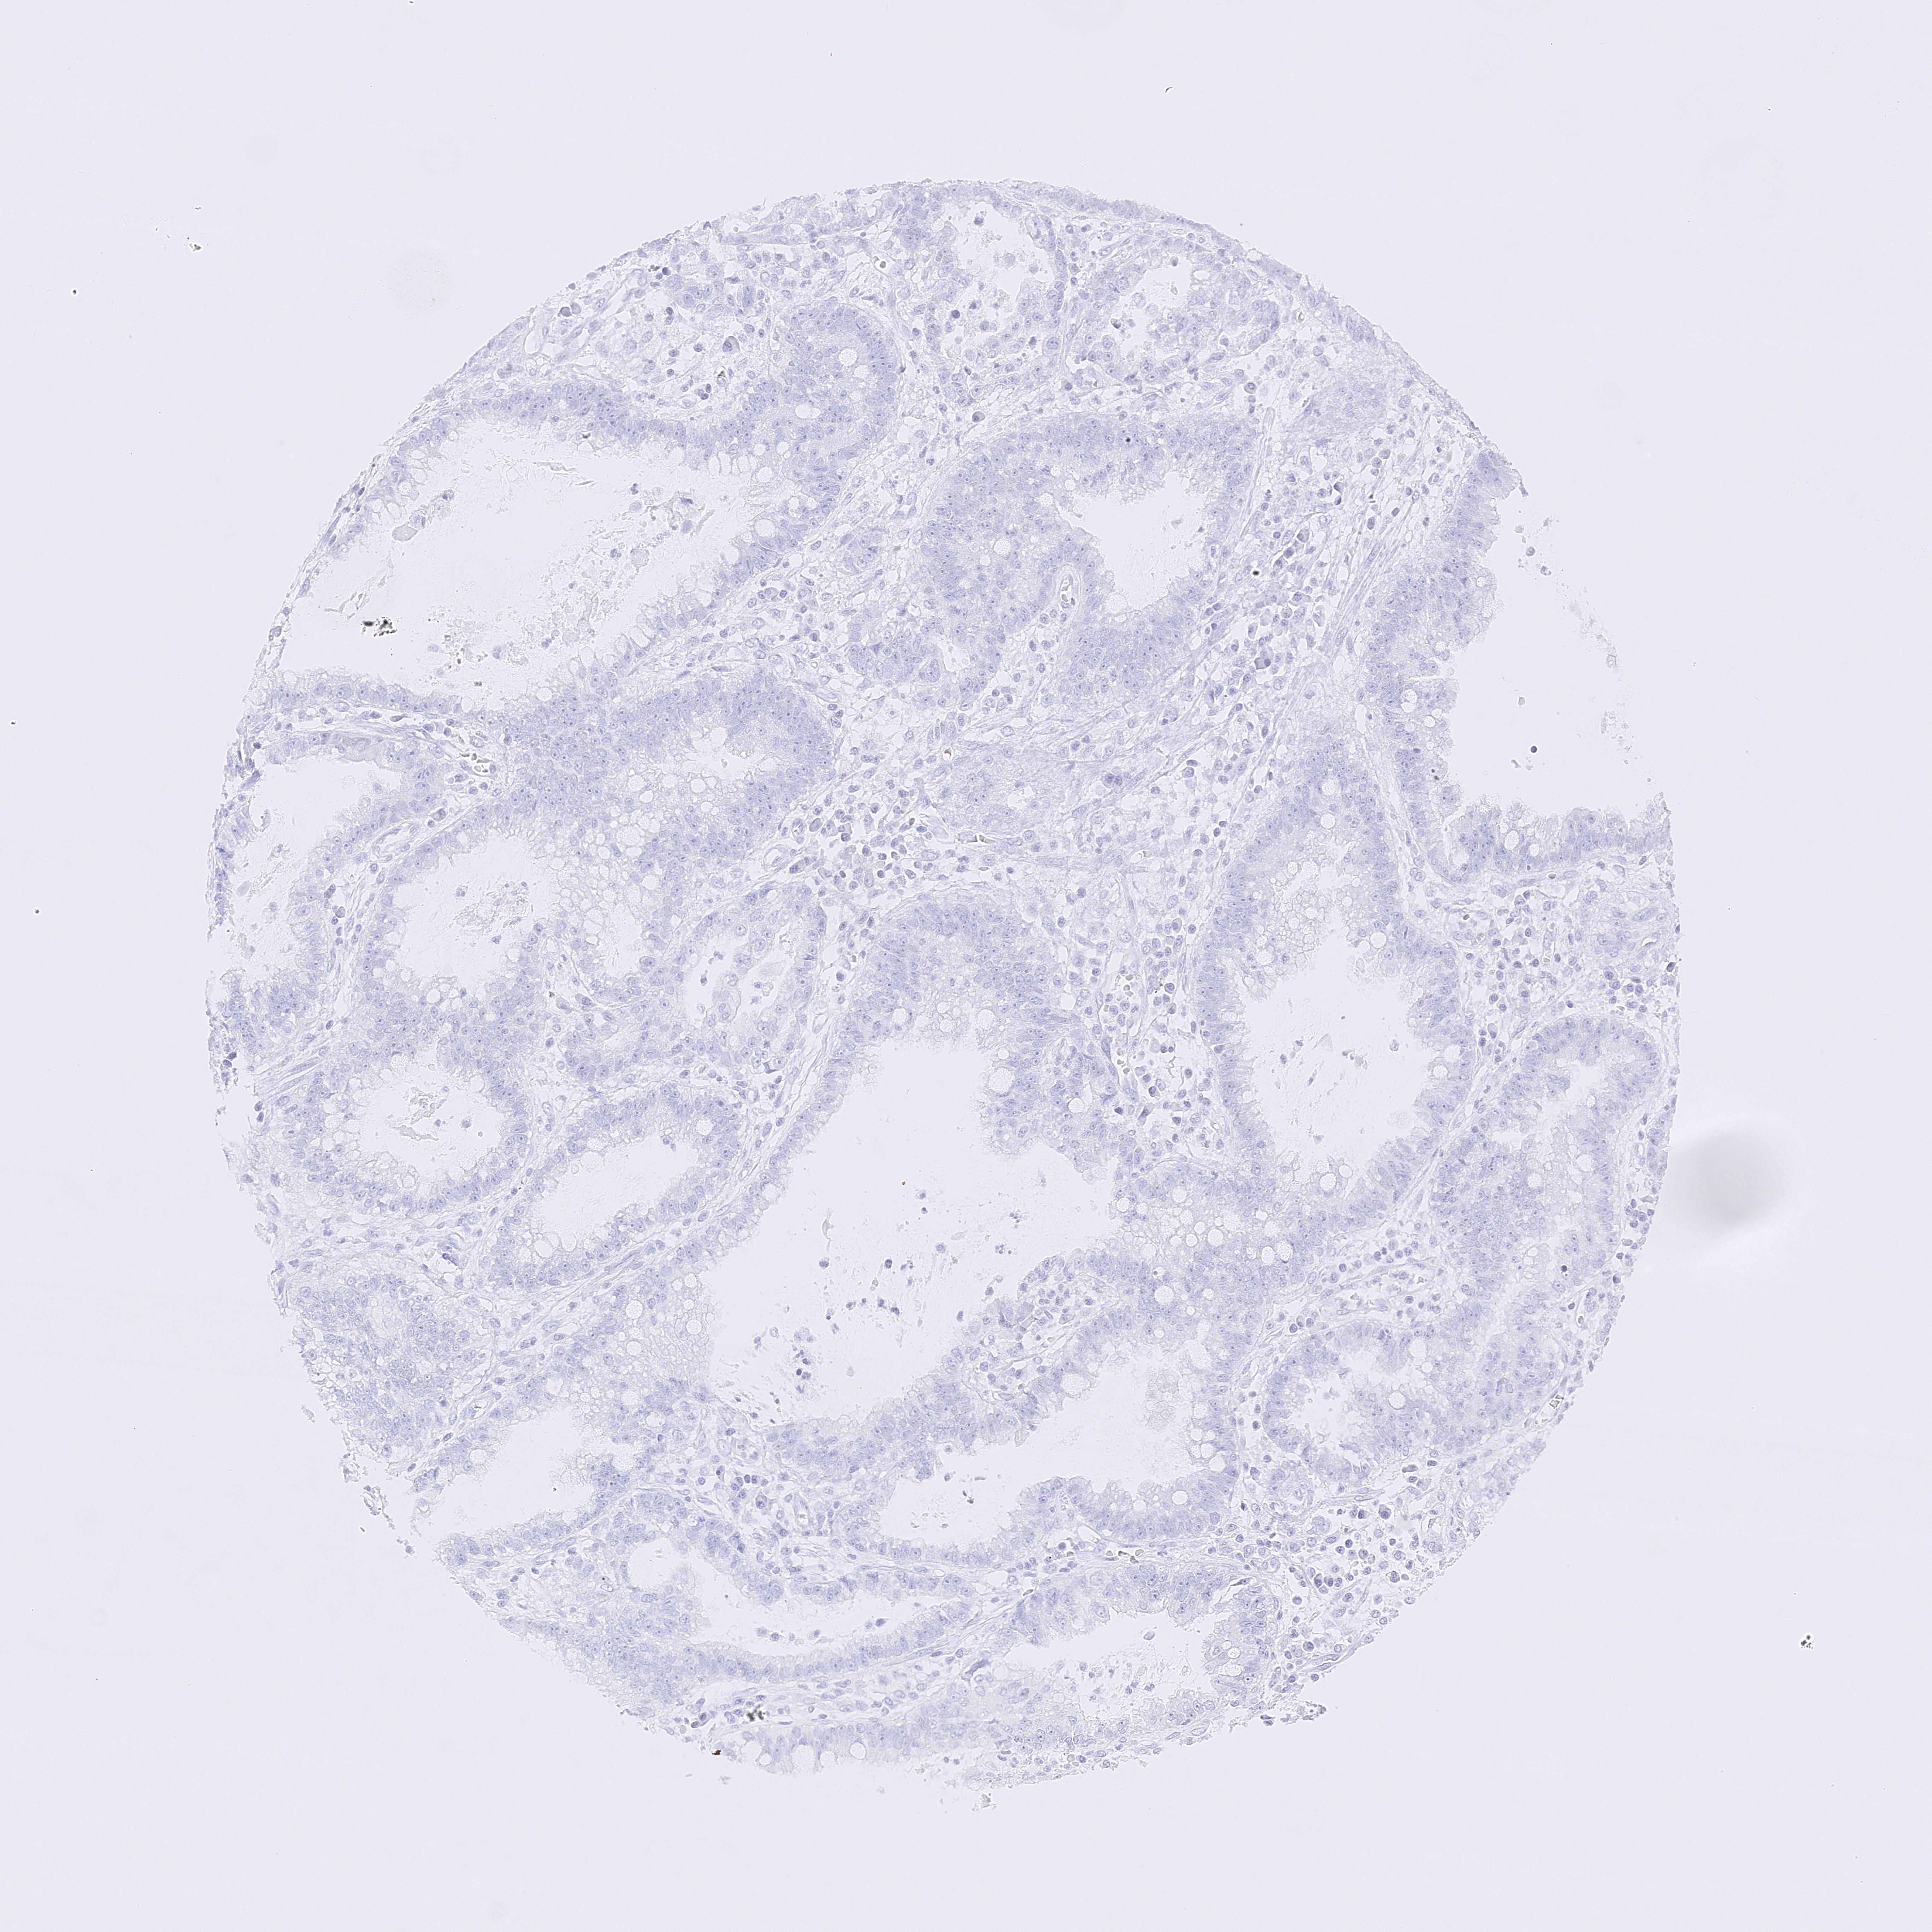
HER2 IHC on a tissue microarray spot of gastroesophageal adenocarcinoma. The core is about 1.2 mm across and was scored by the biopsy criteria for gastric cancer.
HER2 score: 0, negative. This score means no membrane staining, or staining in fewer than 5 tumor cells.